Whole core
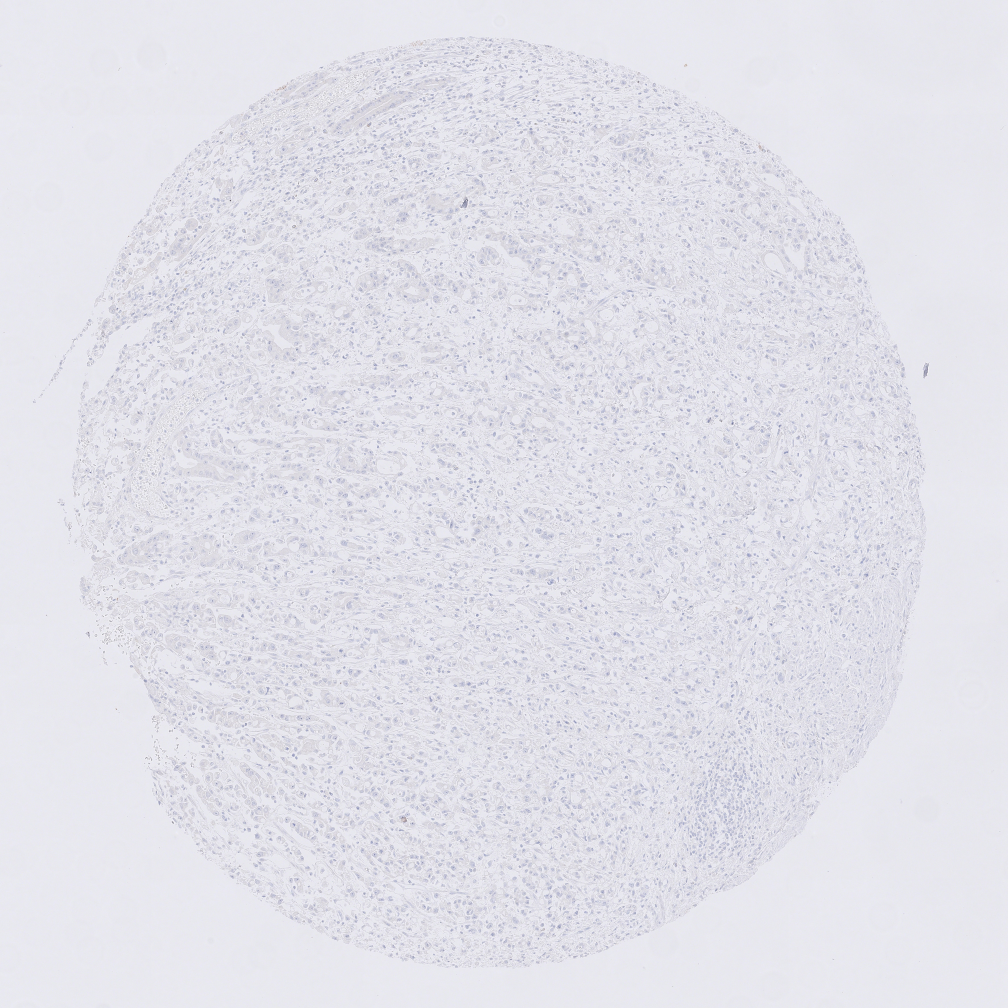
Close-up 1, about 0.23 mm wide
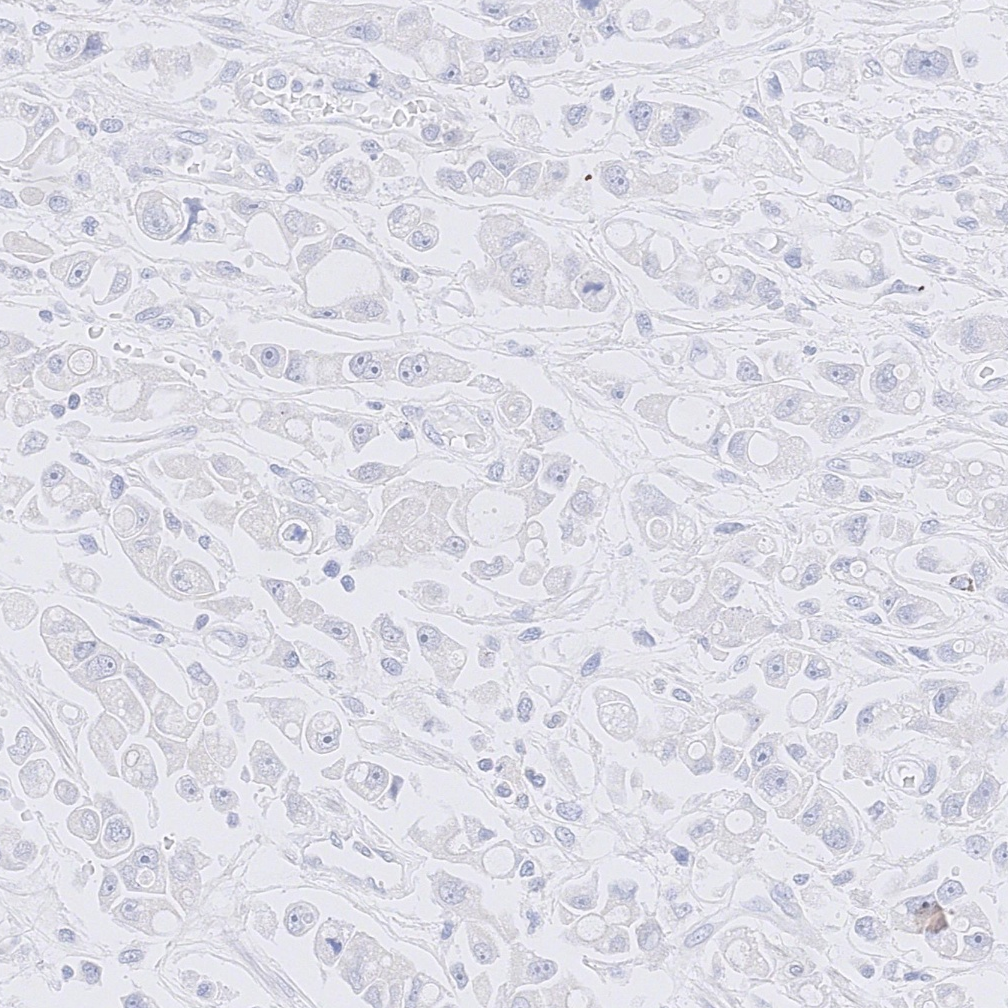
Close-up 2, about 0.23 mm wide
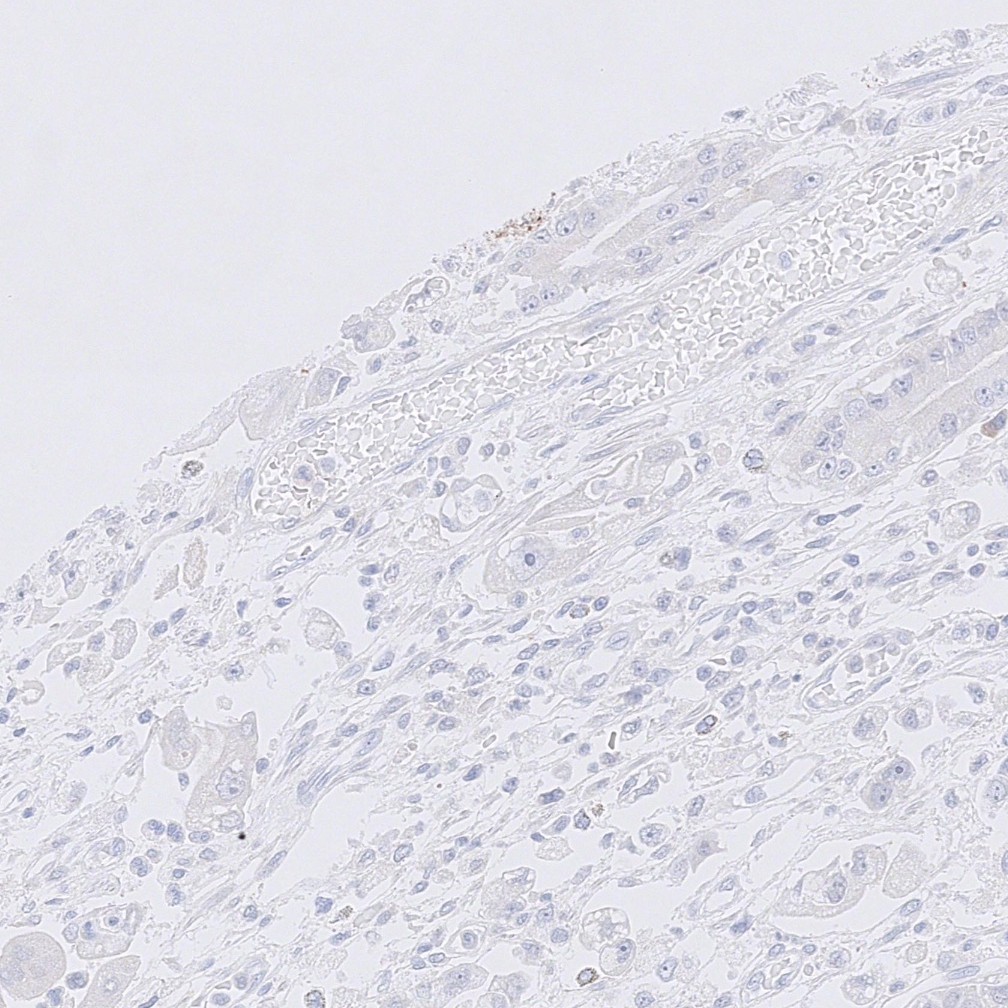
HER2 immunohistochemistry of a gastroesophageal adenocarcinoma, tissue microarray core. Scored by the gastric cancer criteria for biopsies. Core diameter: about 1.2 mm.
HER2 status: negative